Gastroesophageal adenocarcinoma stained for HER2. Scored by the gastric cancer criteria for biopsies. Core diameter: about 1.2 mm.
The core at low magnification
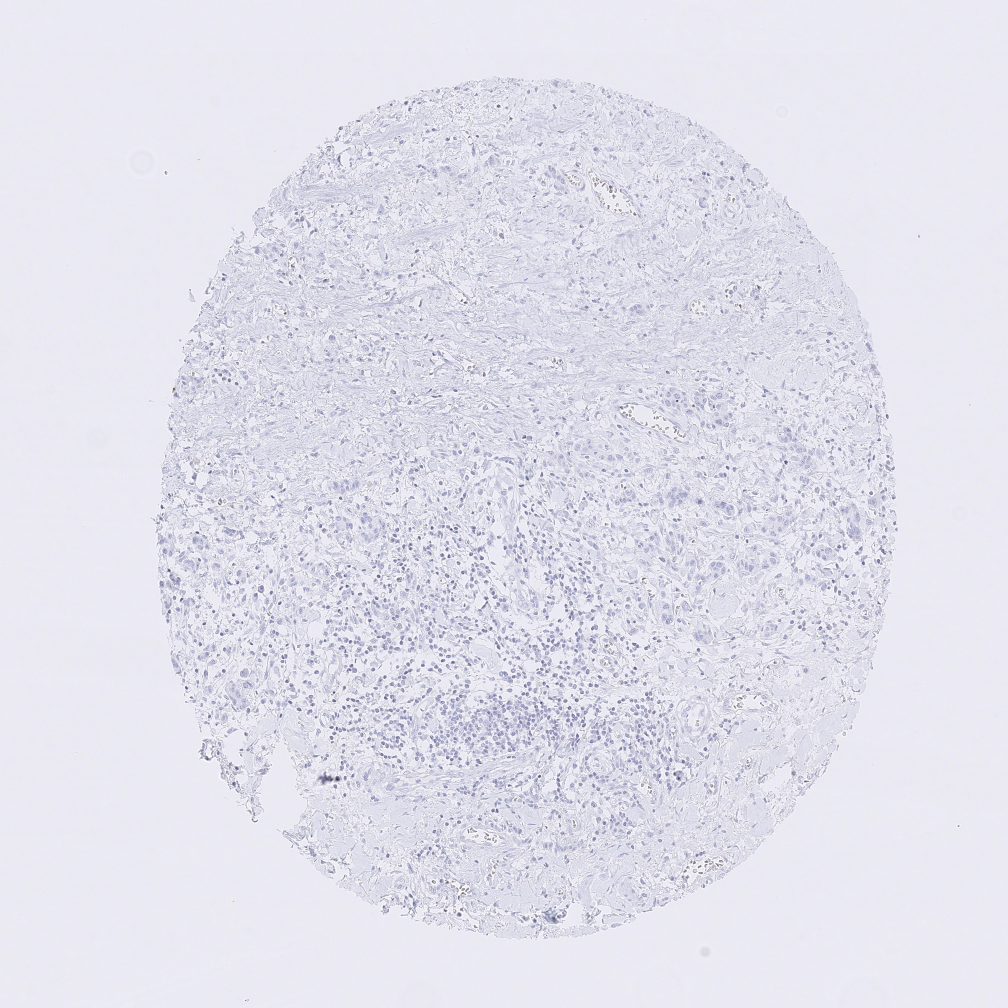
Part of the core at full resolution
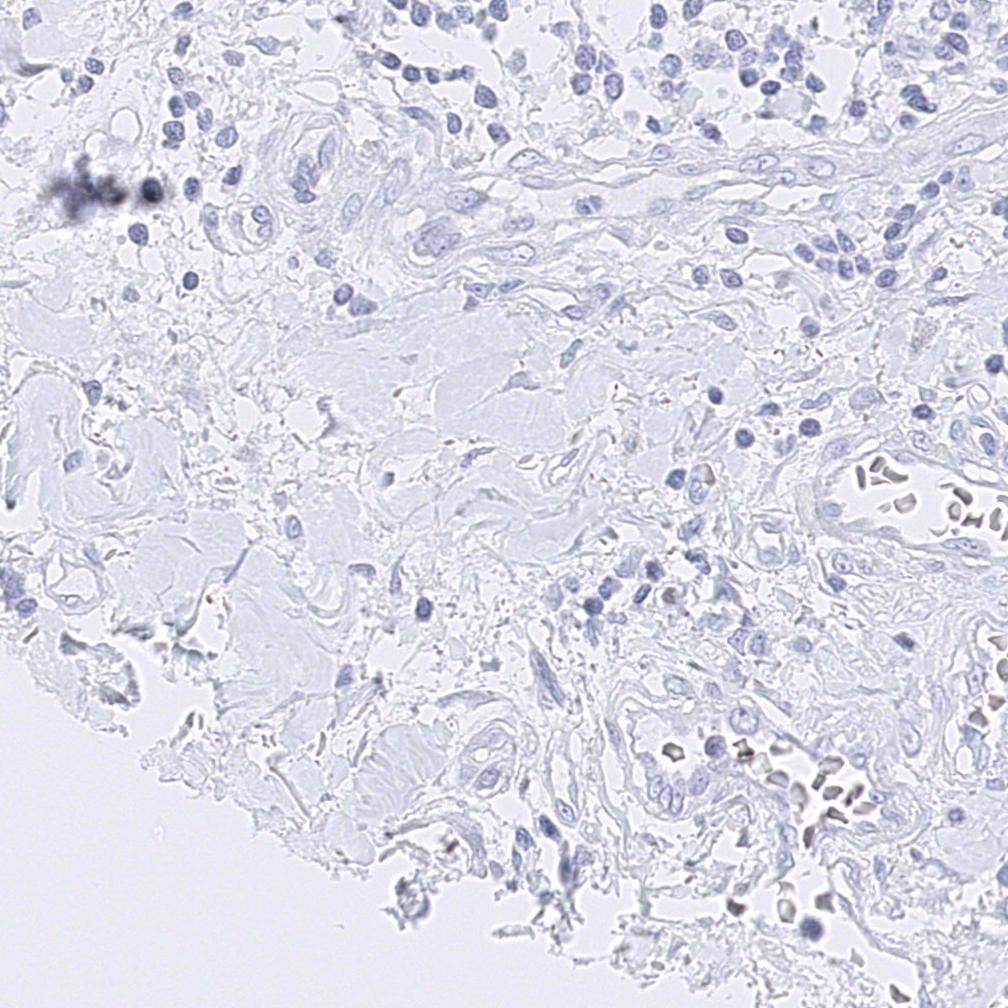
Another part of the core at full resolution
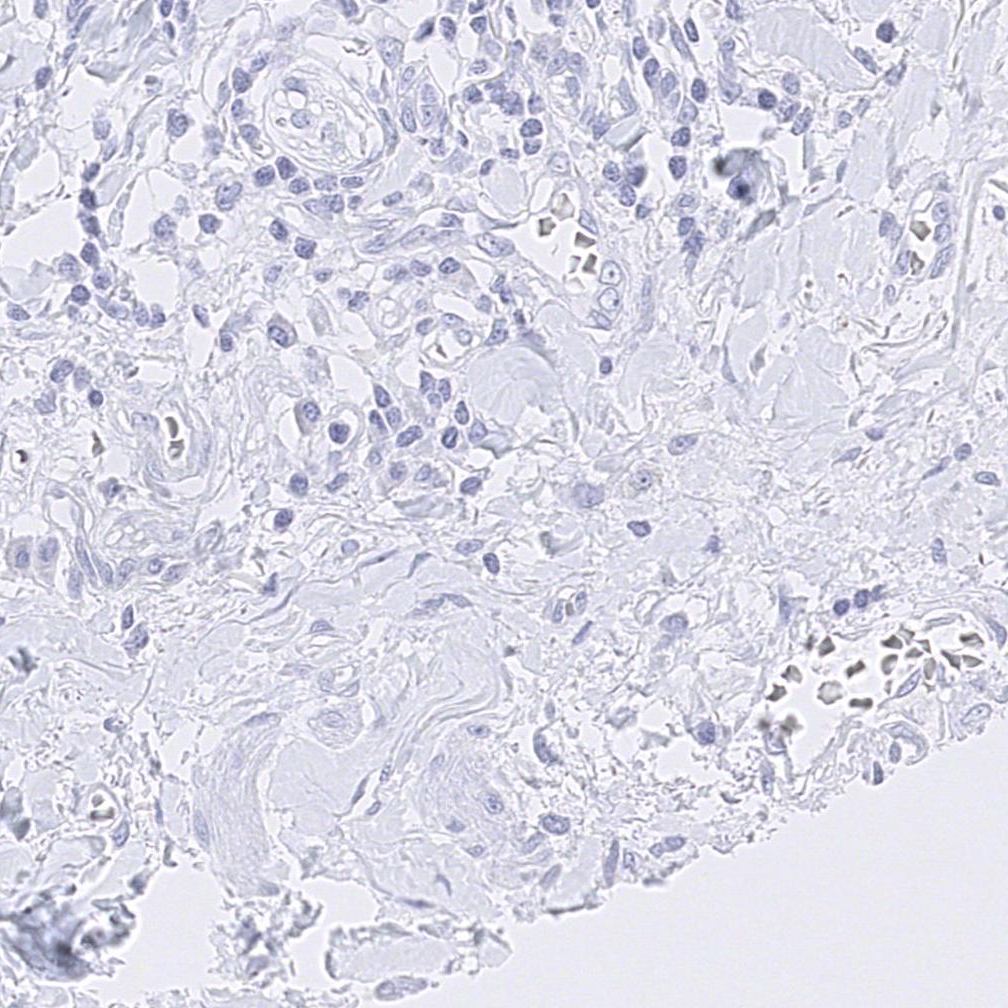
HER2 IHC score: 0
Interpretation: negative